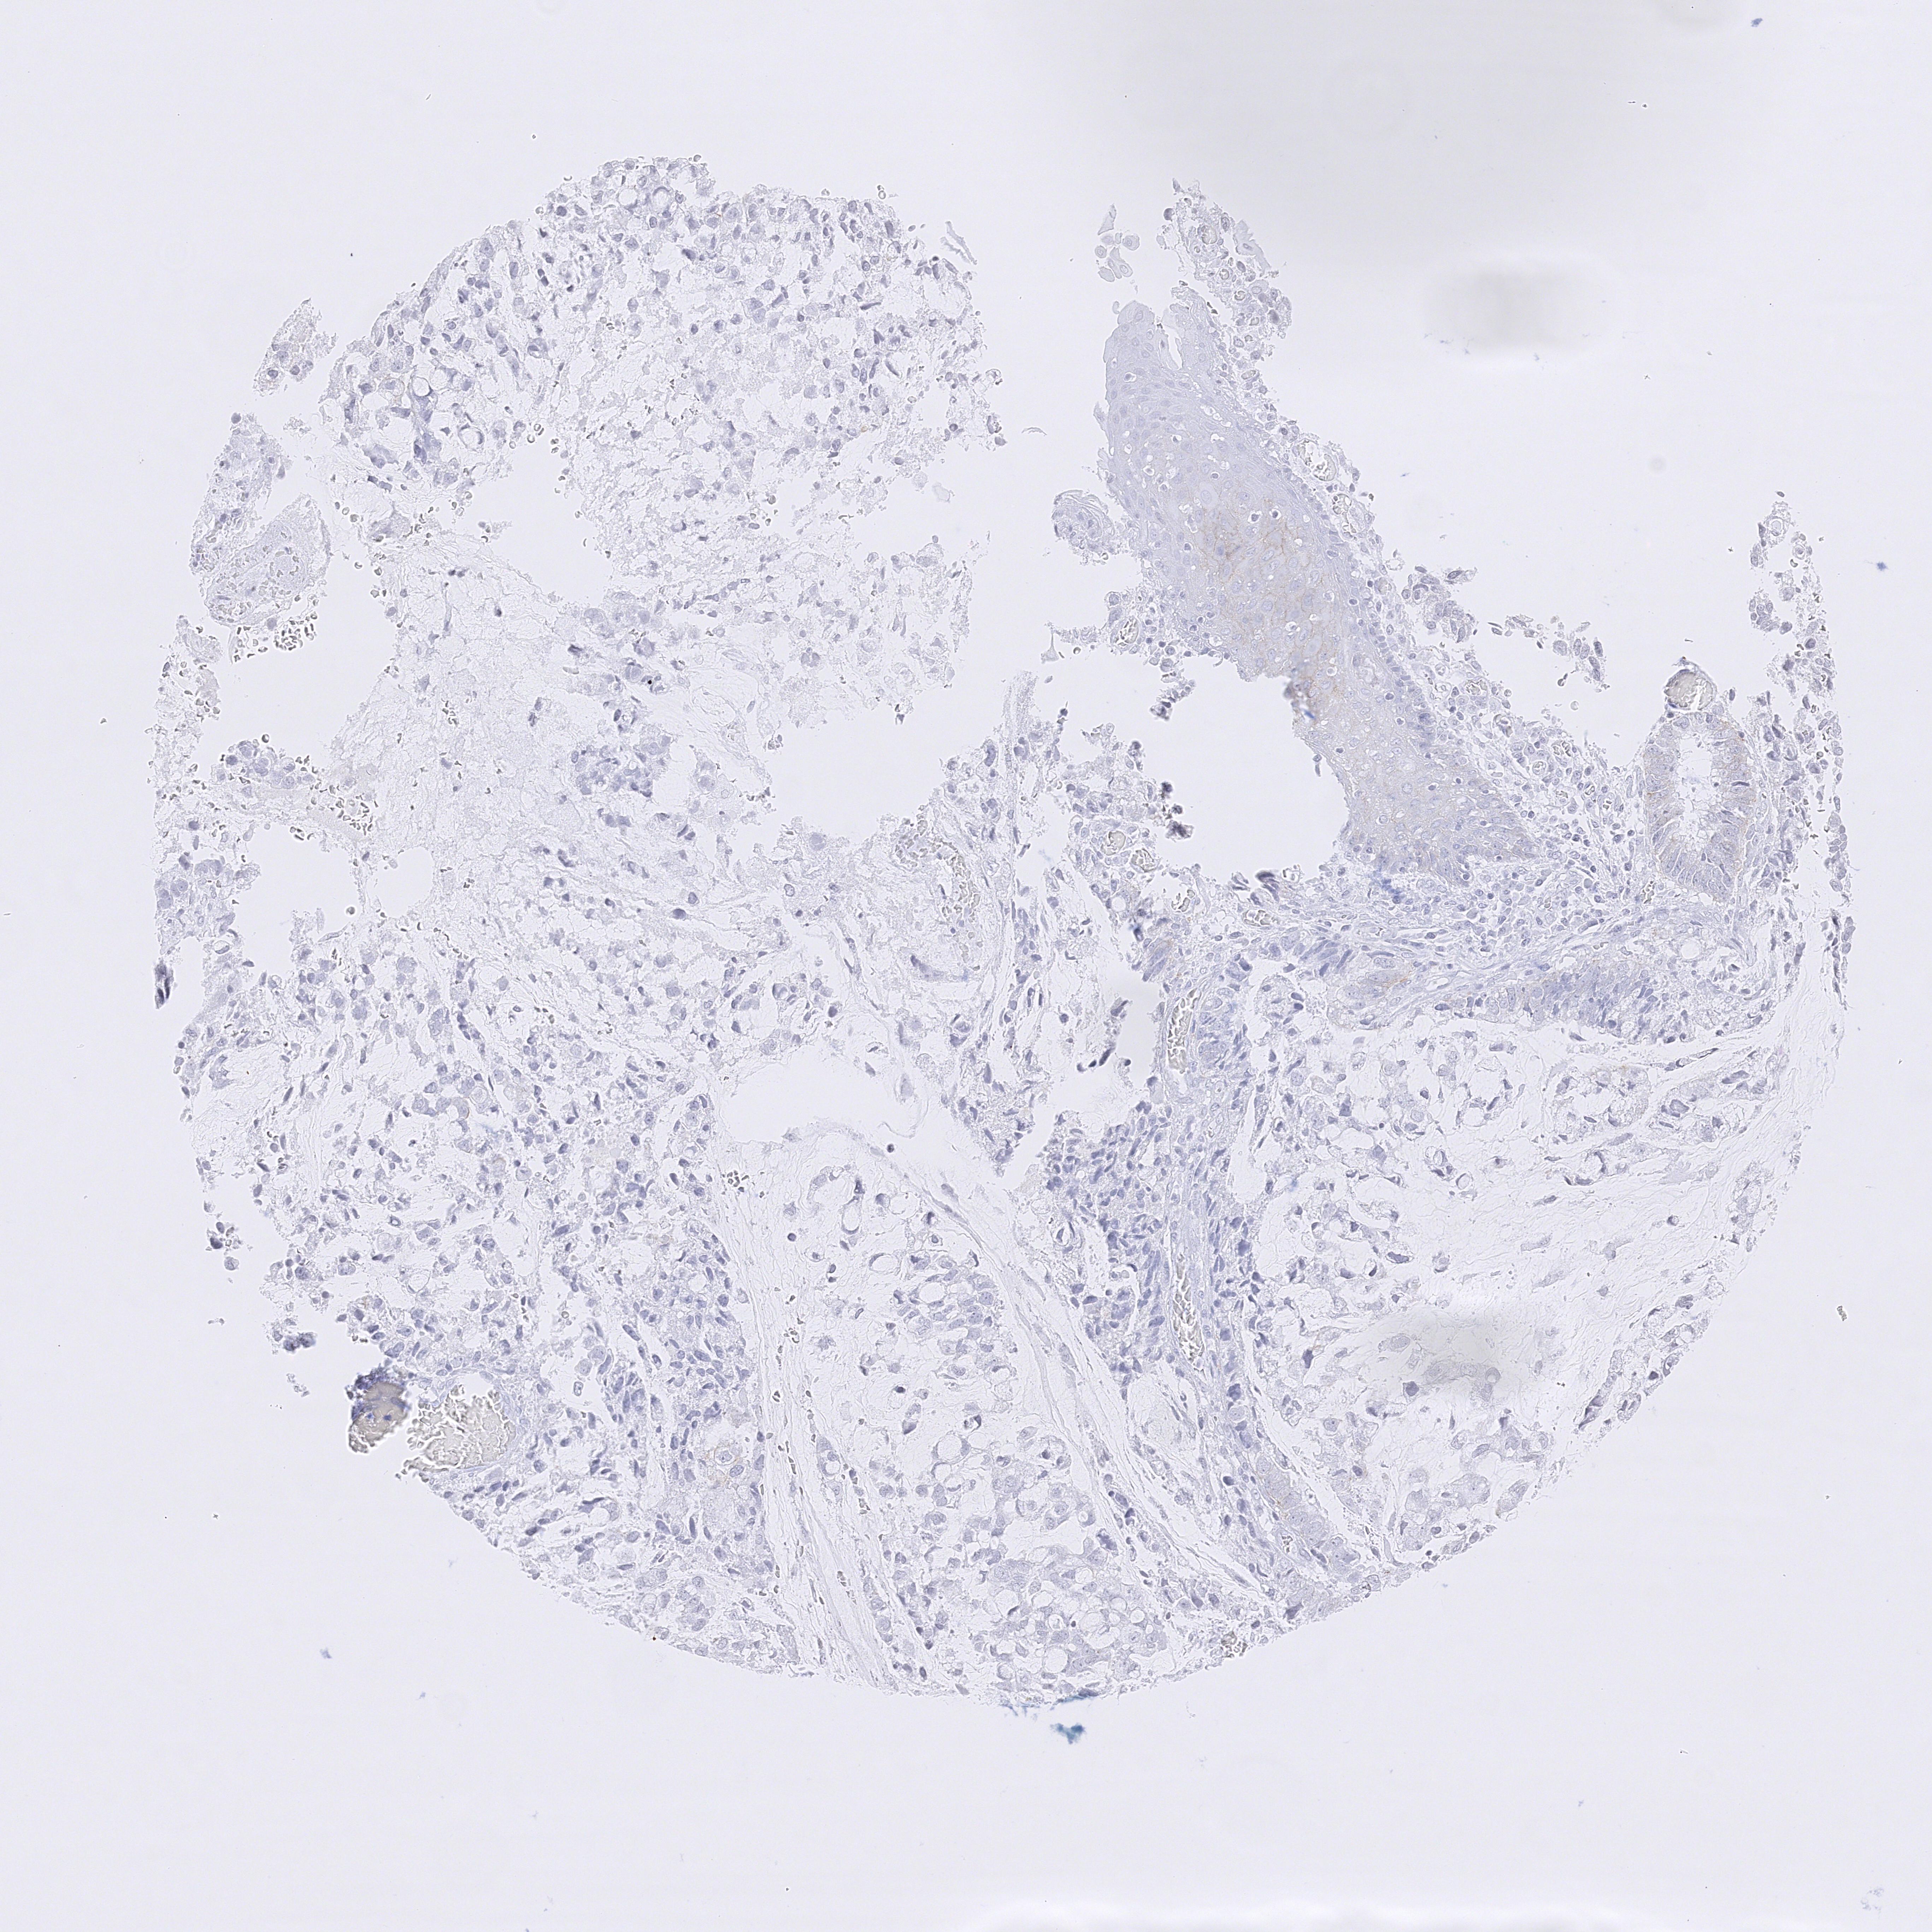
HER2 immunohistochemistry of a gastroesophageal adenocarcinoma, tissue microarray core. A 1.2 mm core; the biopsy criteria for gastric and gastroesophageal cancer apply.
HER2 score: 0
Interpretation: negative